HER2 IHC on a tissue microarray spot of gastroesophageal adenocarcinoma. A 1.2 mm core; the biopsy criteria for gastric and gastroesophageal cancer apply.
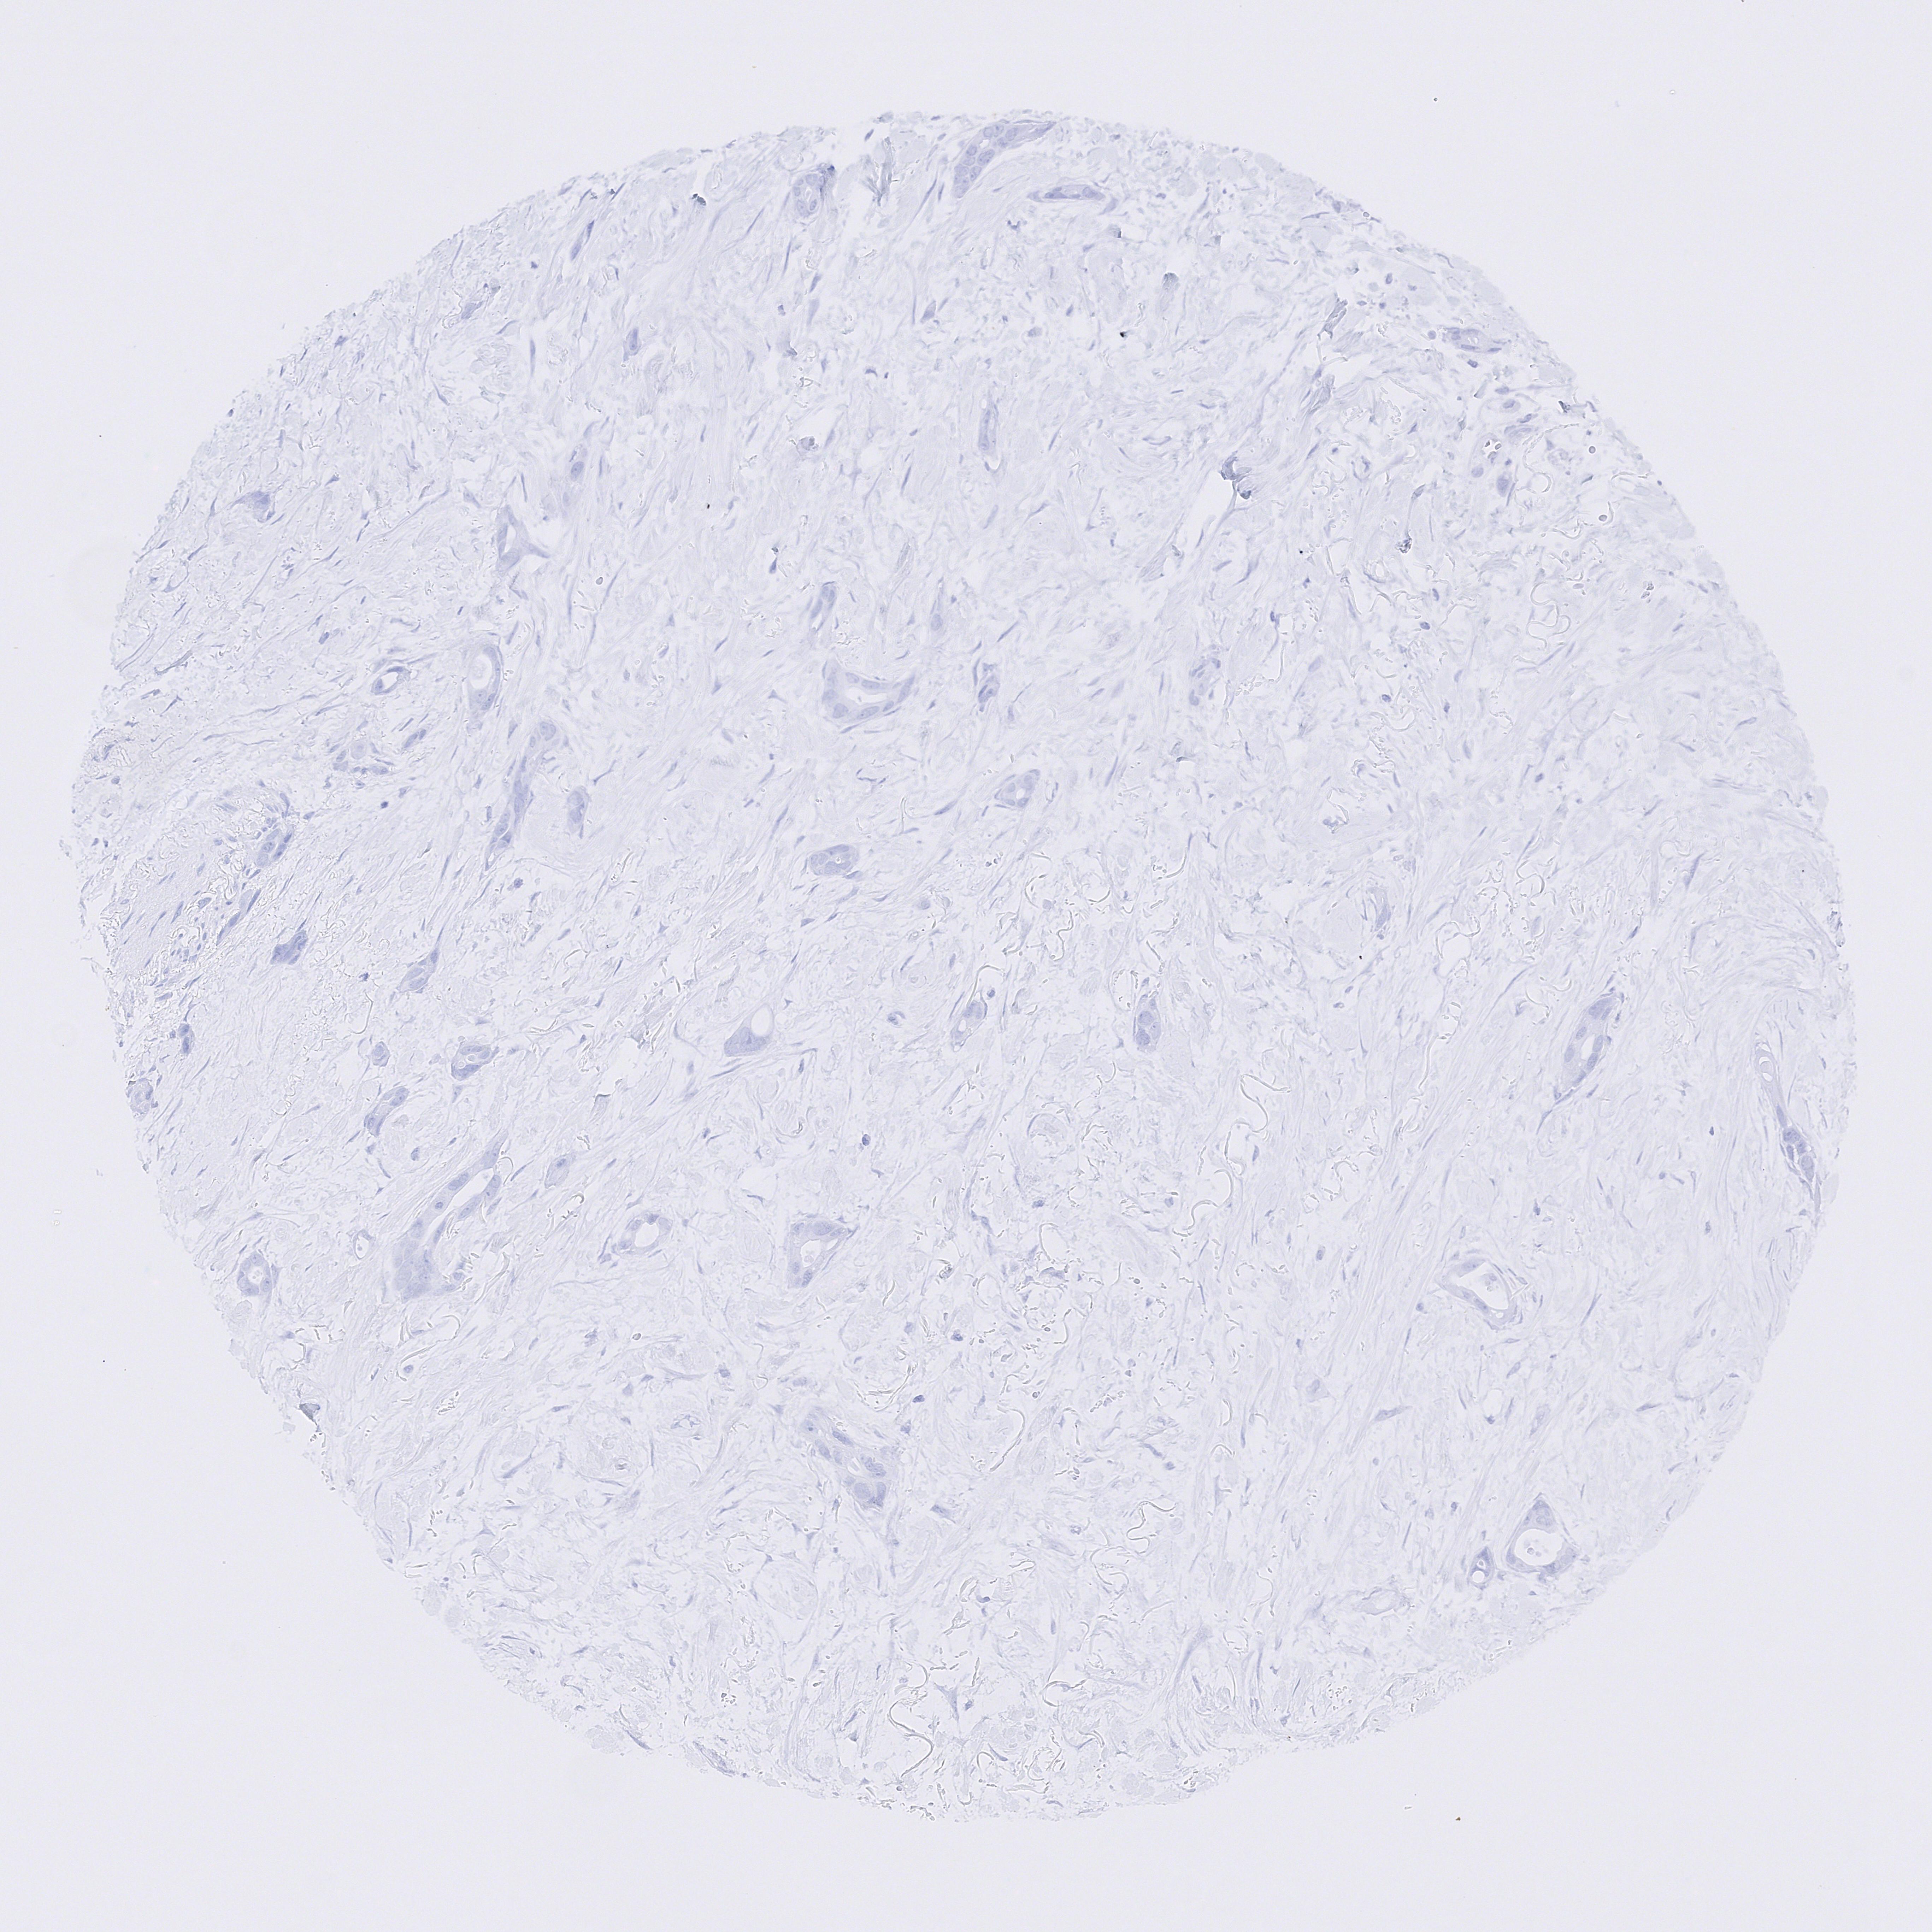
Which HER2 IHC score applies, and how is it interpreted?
IHC score: 0 (negative).